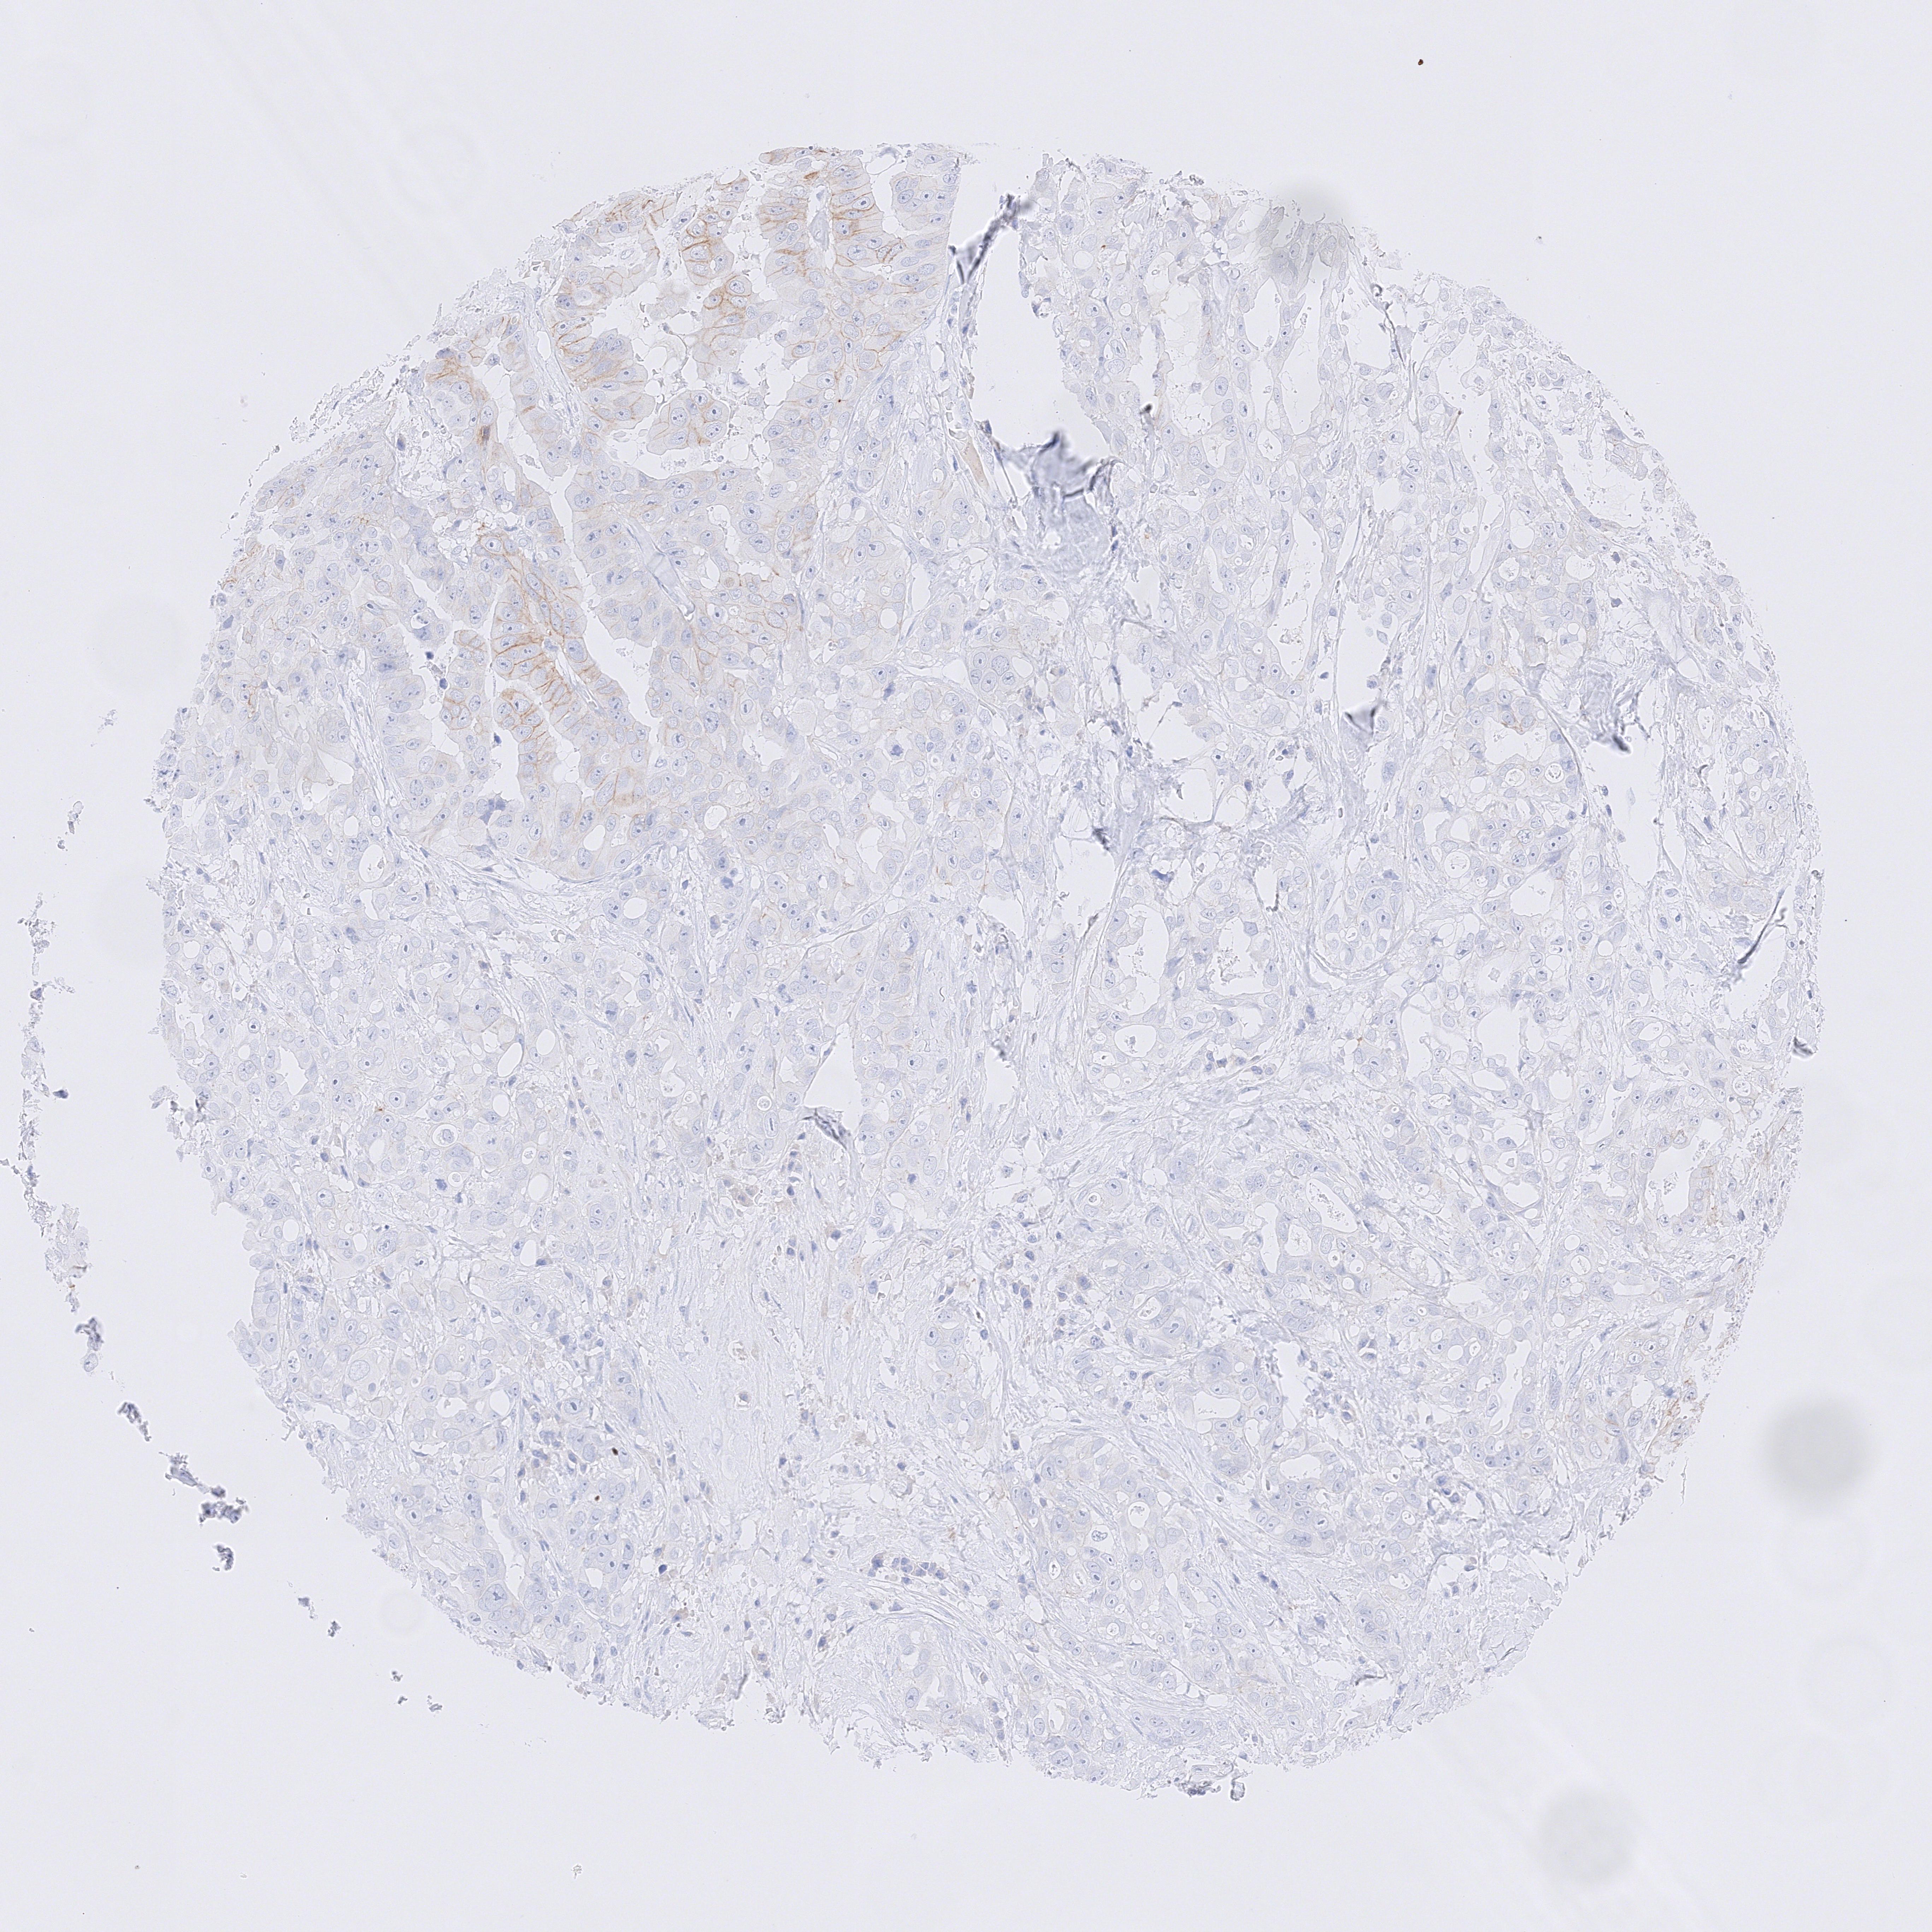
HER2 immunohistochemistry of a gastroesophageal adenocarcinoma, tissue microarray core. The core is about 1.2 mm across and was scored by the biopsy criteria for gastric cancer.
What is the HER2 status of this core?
HER2 status: negative.